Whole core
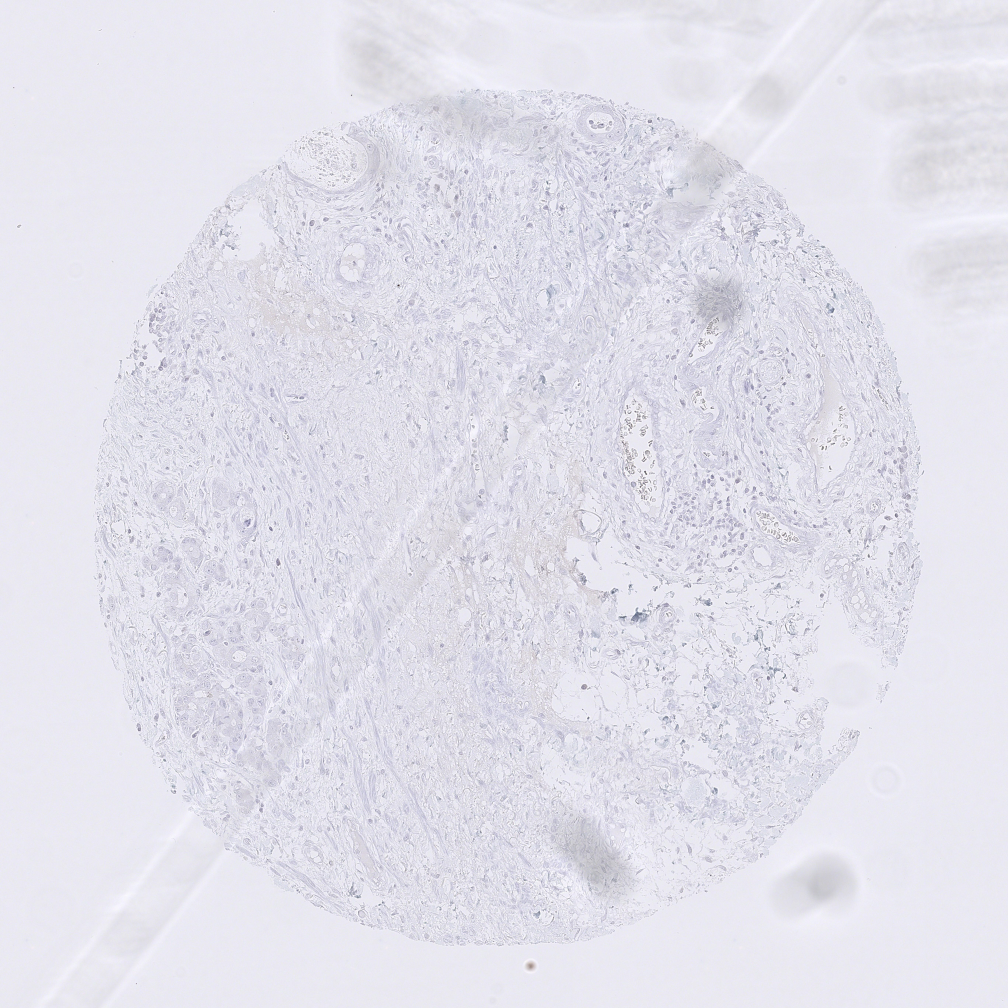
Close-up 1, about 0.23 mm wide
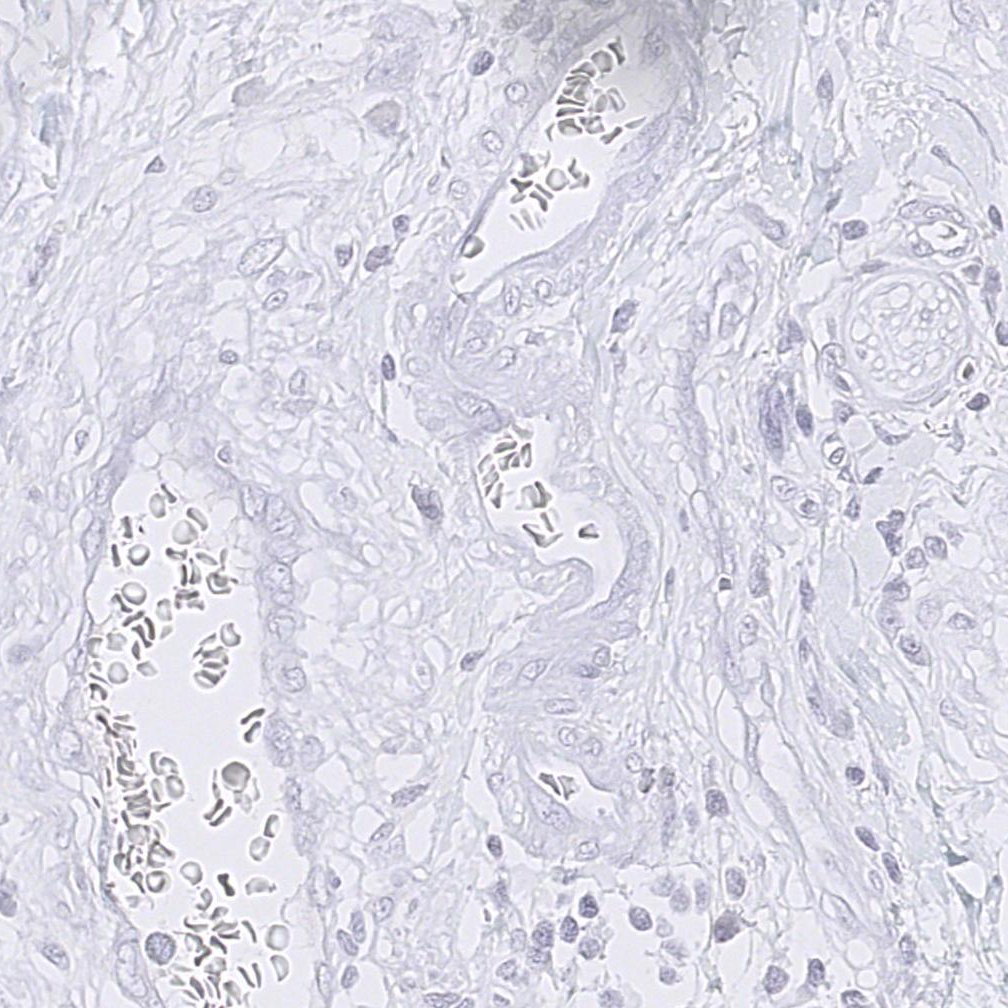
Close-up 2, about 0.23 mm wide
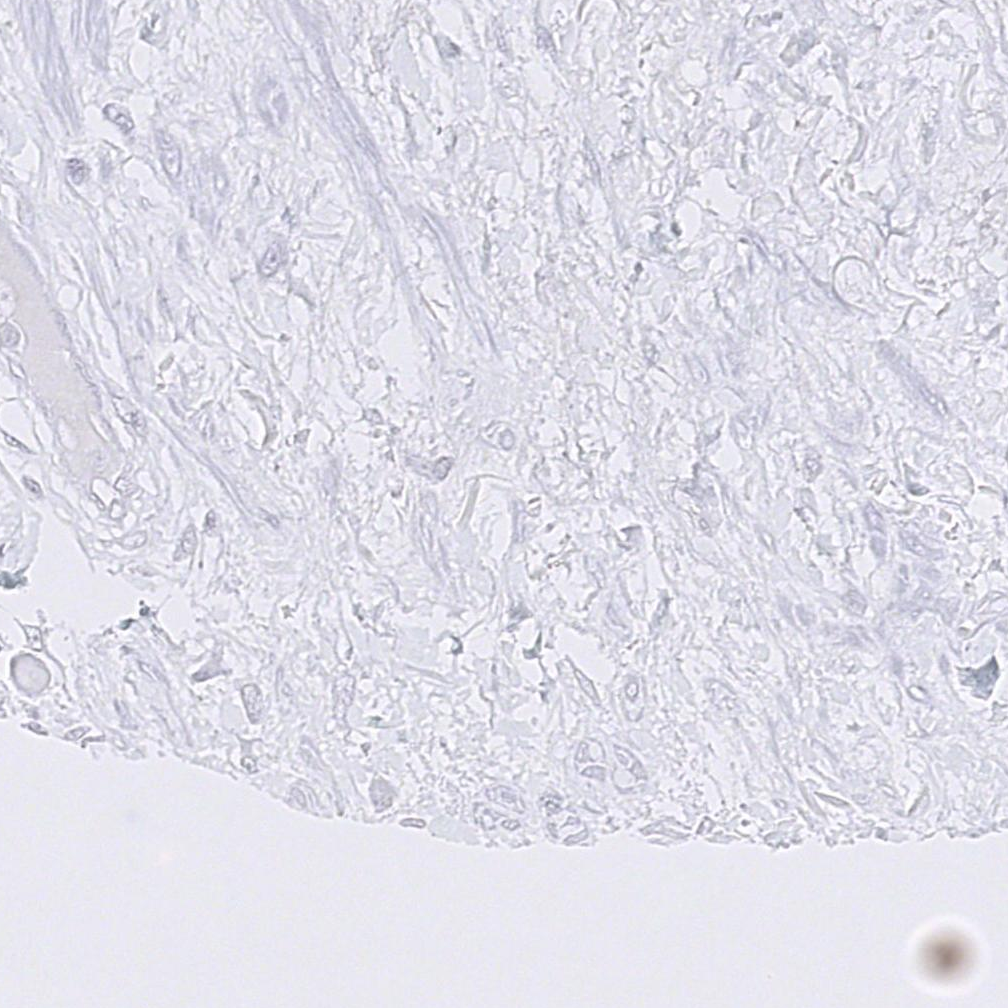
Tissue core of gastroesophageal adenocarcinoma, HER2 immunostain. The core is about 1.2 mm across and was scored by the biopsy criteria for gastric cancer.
Negative for HER2 by immunohistochemistry (score 1+).